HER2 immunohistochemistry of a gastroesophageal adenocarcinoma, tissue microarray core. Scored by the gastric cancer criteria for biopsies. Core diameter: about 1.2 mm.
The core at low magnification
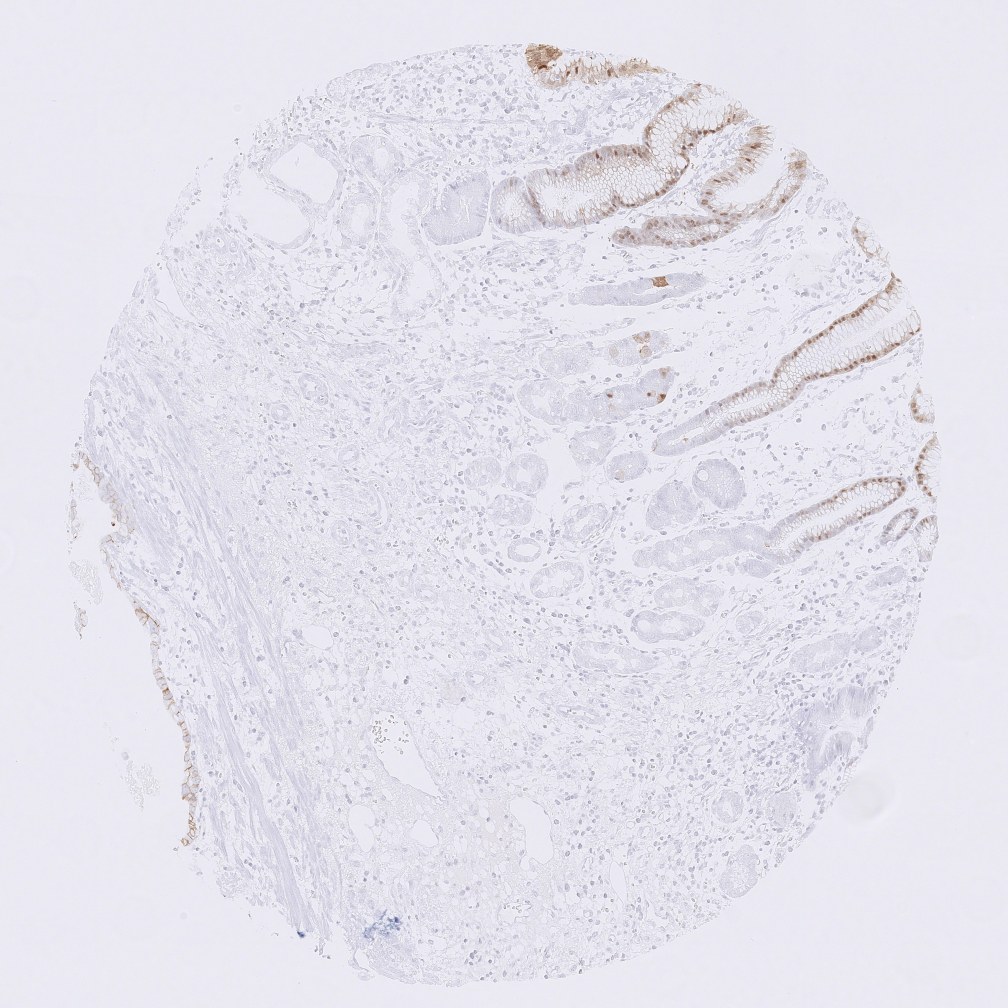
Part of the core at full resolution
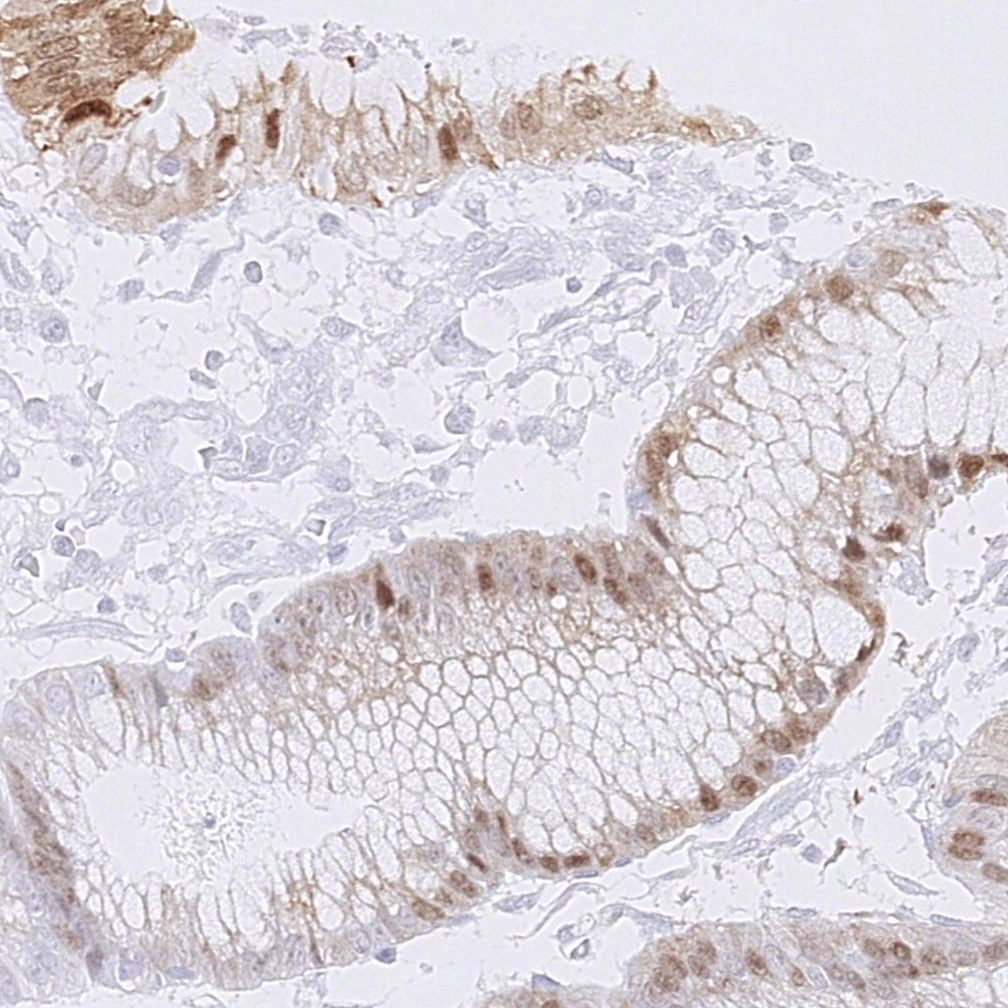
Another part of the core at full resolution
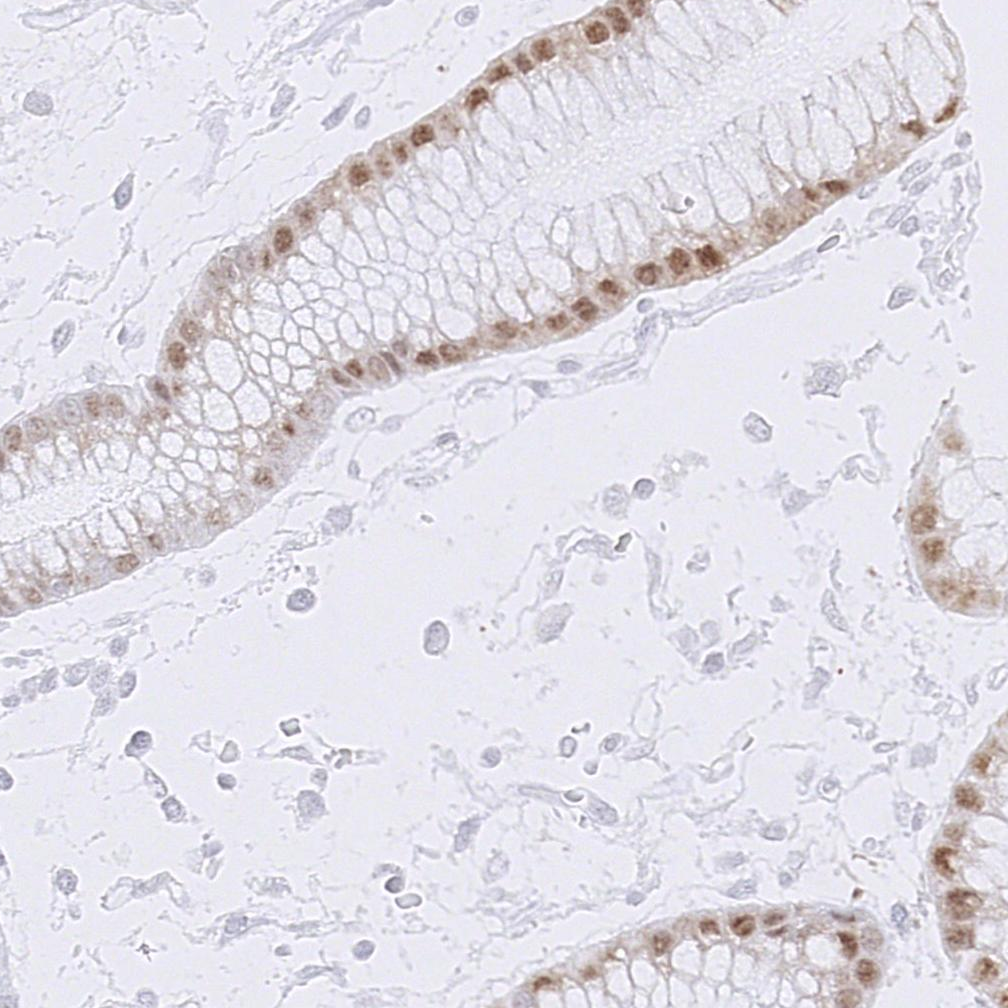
IHC score: 2+
Interpretation: equivocal. In situ hybridization is needed.
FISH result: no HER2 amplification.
The final HER2 status is negative.